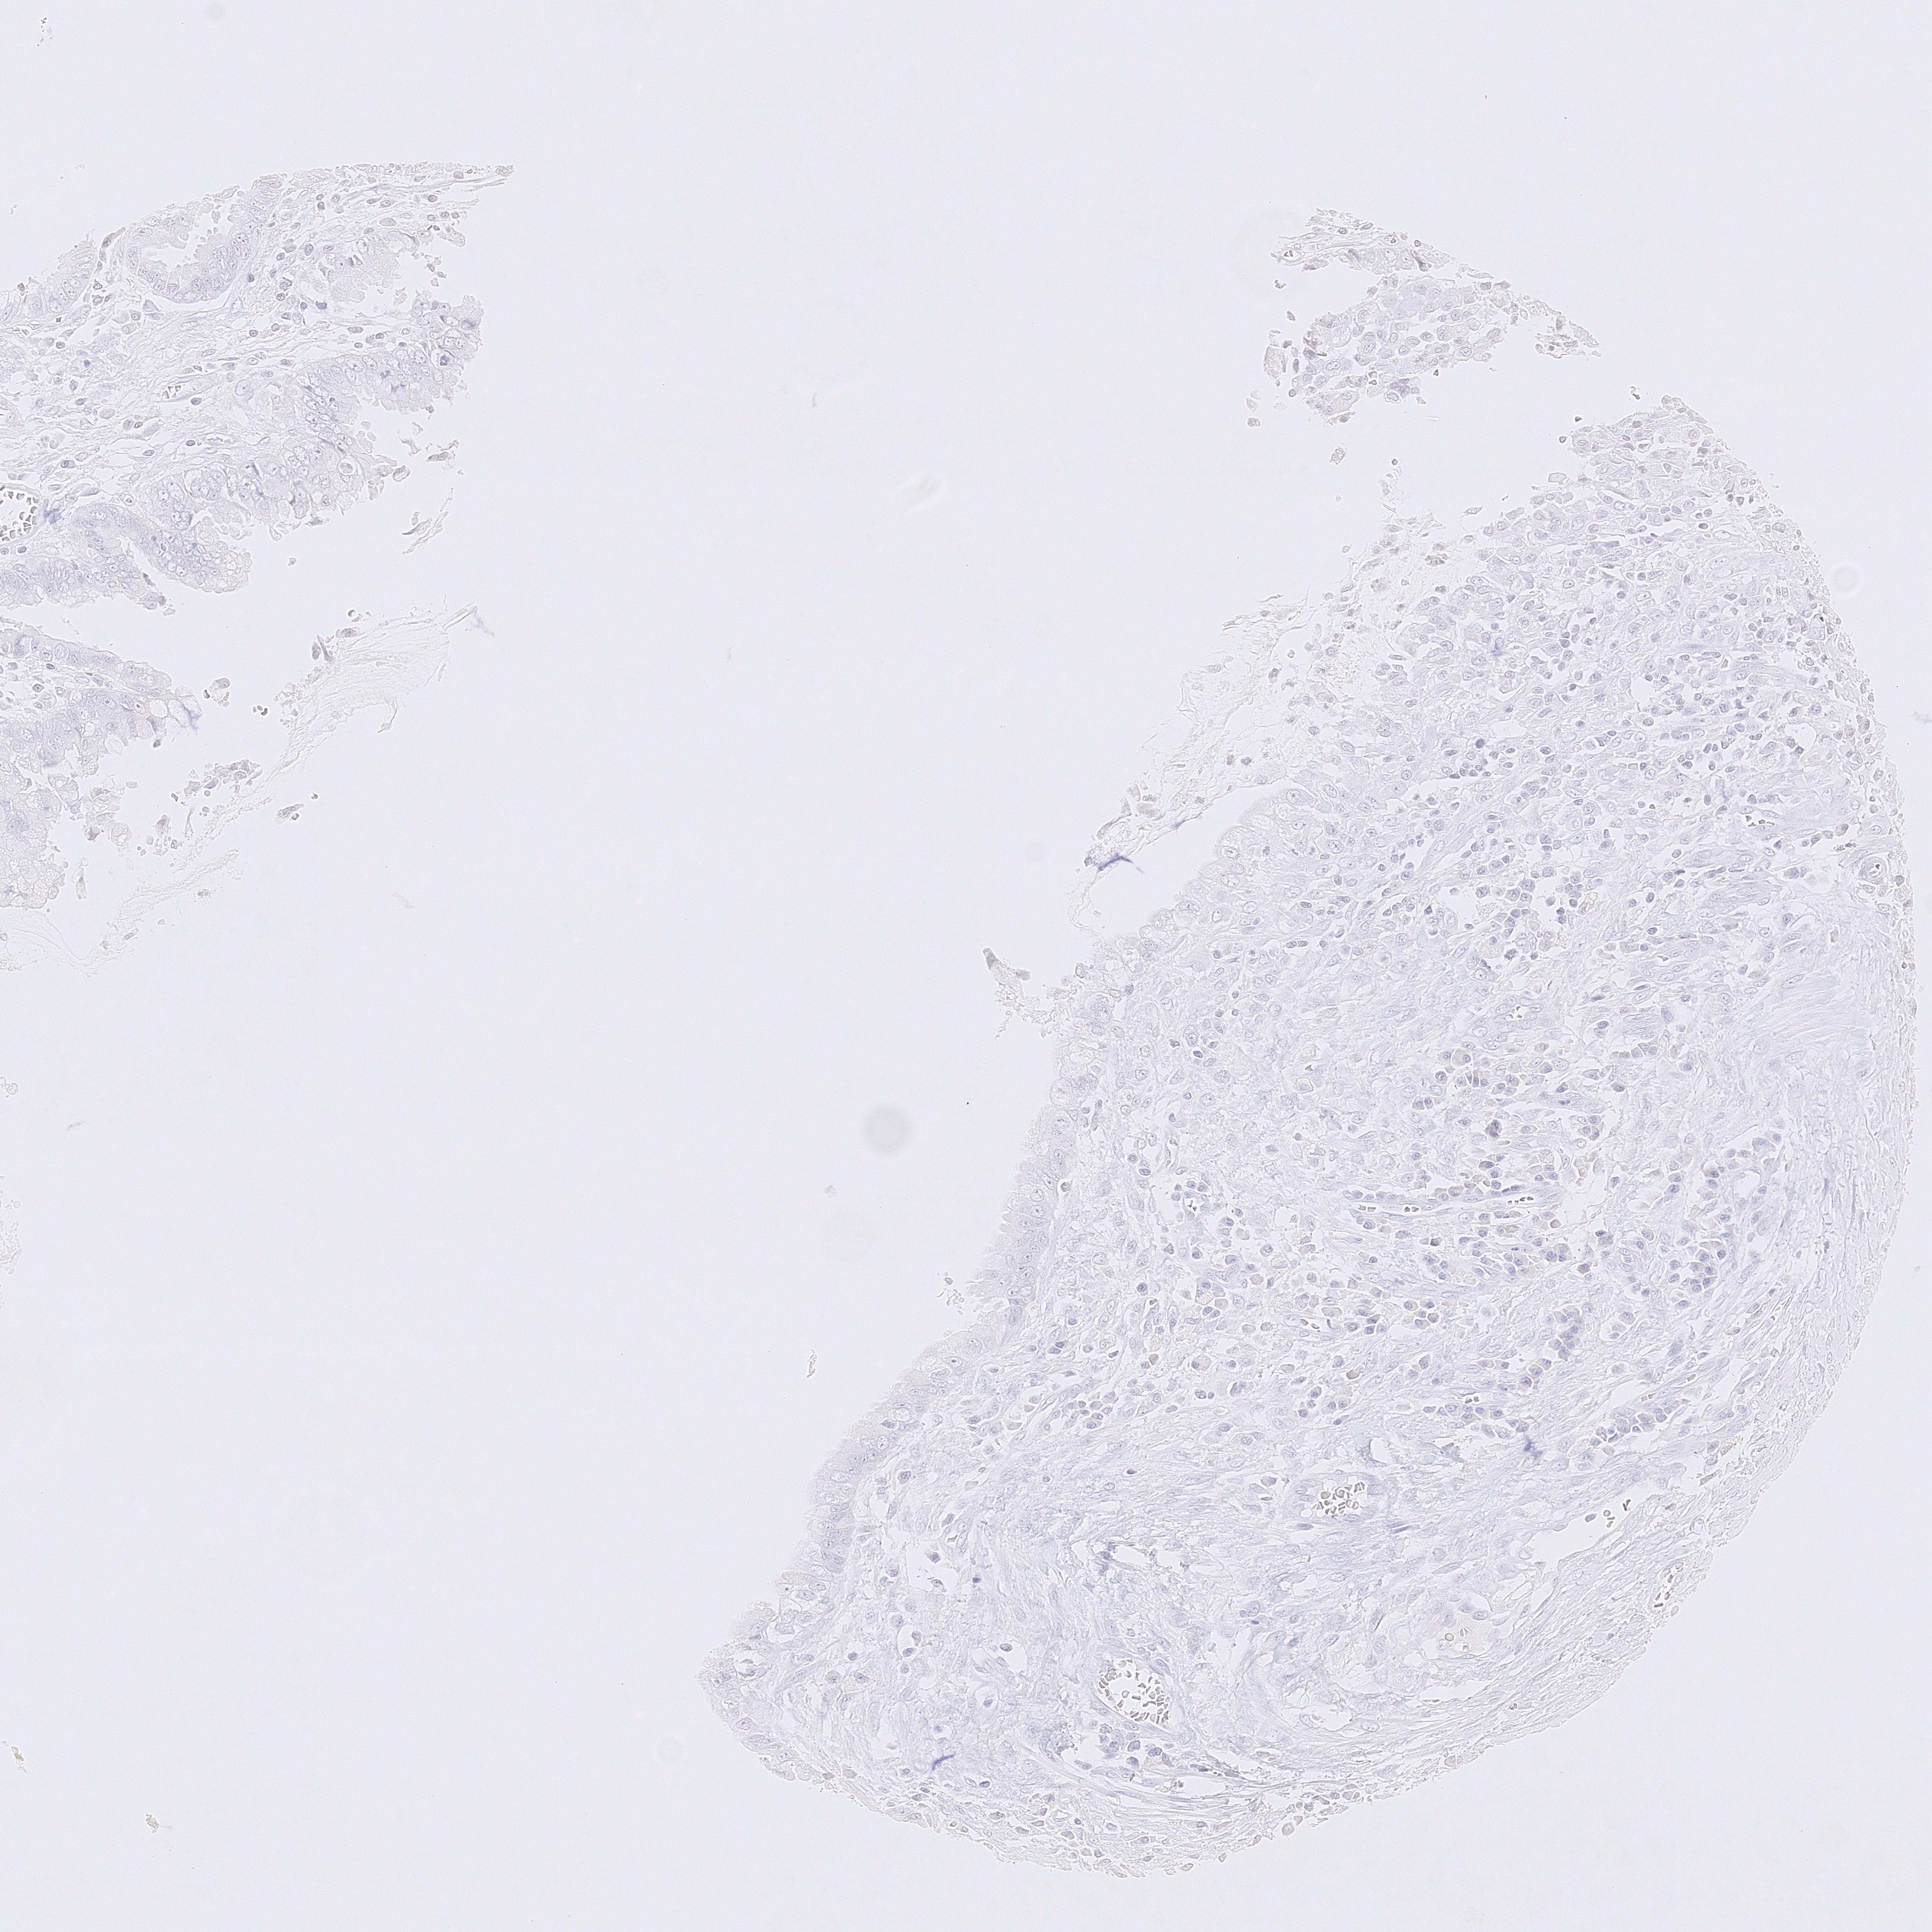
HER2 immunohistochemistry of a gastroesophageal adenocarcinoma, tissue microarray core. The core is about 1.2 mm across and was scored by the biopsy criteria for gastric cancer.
HER2 score: 0
Interpretation: negative